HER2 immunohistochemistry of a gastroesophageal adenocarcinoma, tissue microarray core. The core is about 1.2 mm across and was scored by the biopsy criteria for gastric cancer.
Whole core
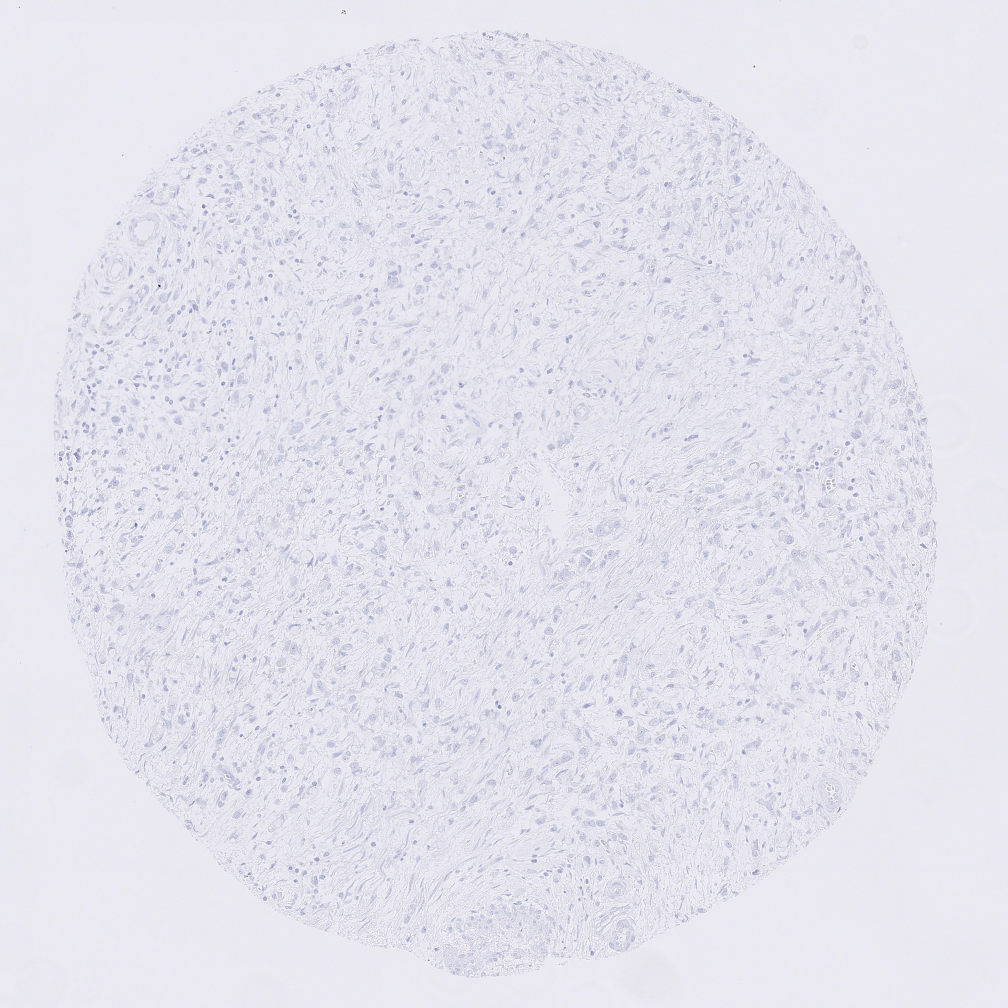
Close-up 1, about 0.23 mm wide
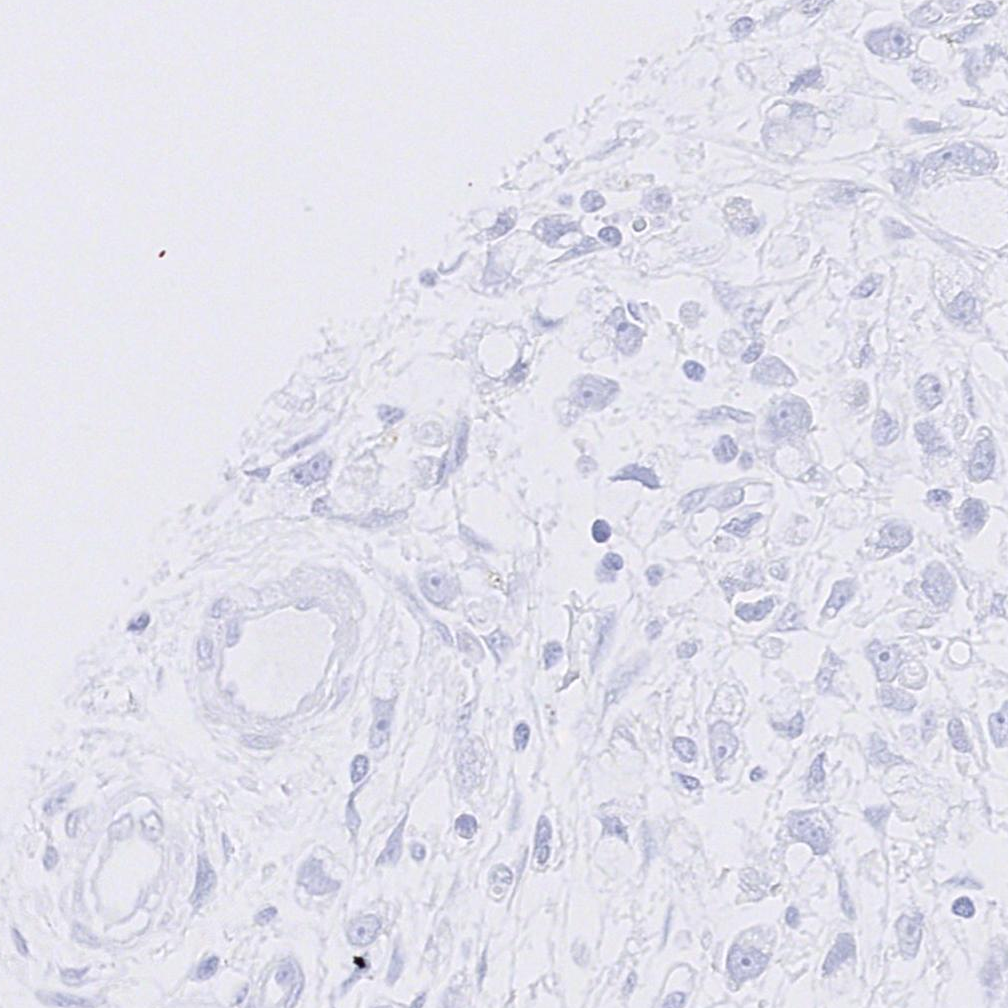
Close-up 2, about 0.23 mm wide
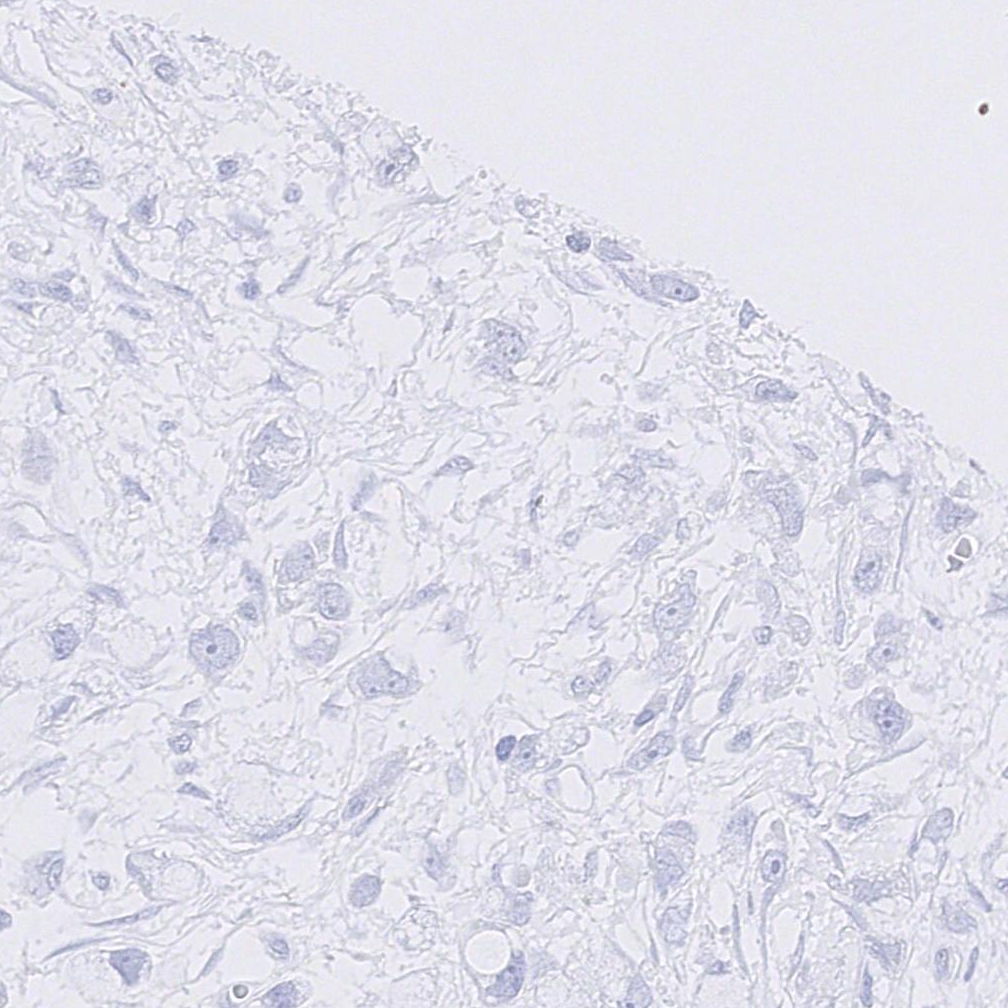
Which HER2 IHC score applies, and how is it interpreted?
HER2 score 0, negative.